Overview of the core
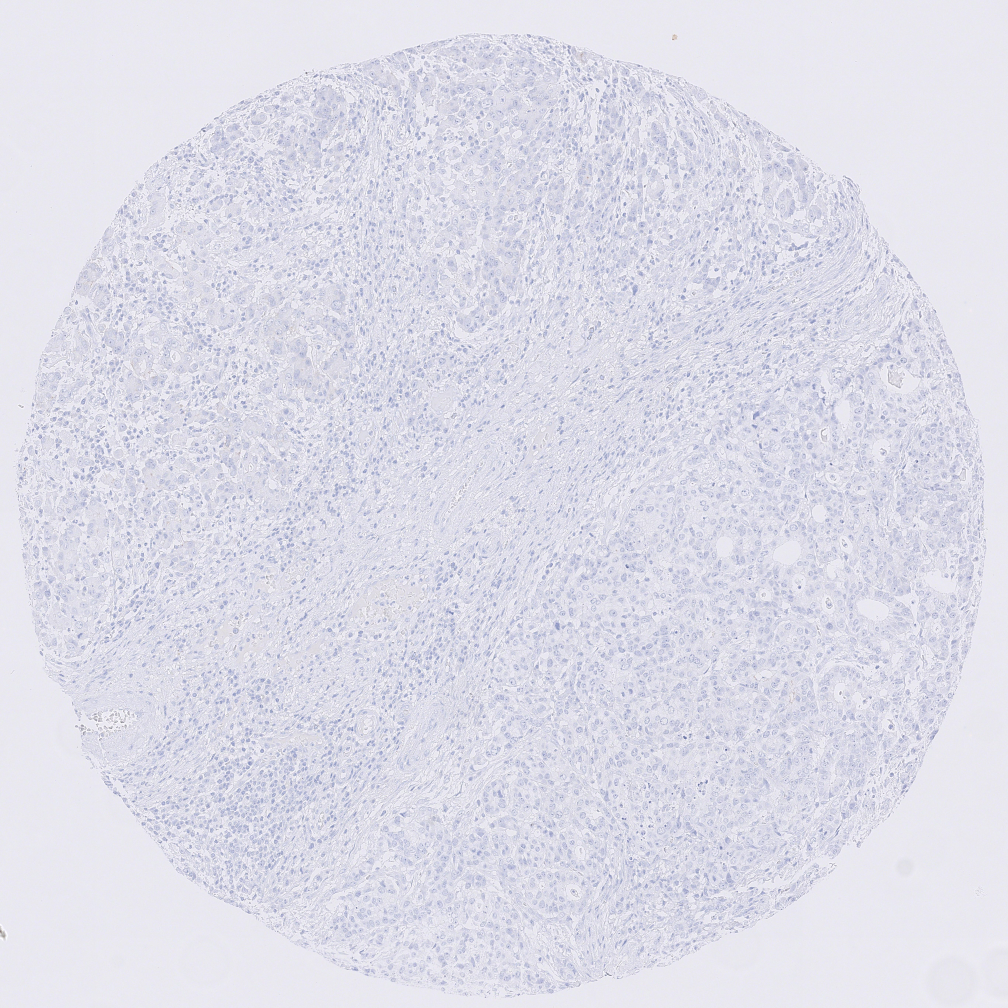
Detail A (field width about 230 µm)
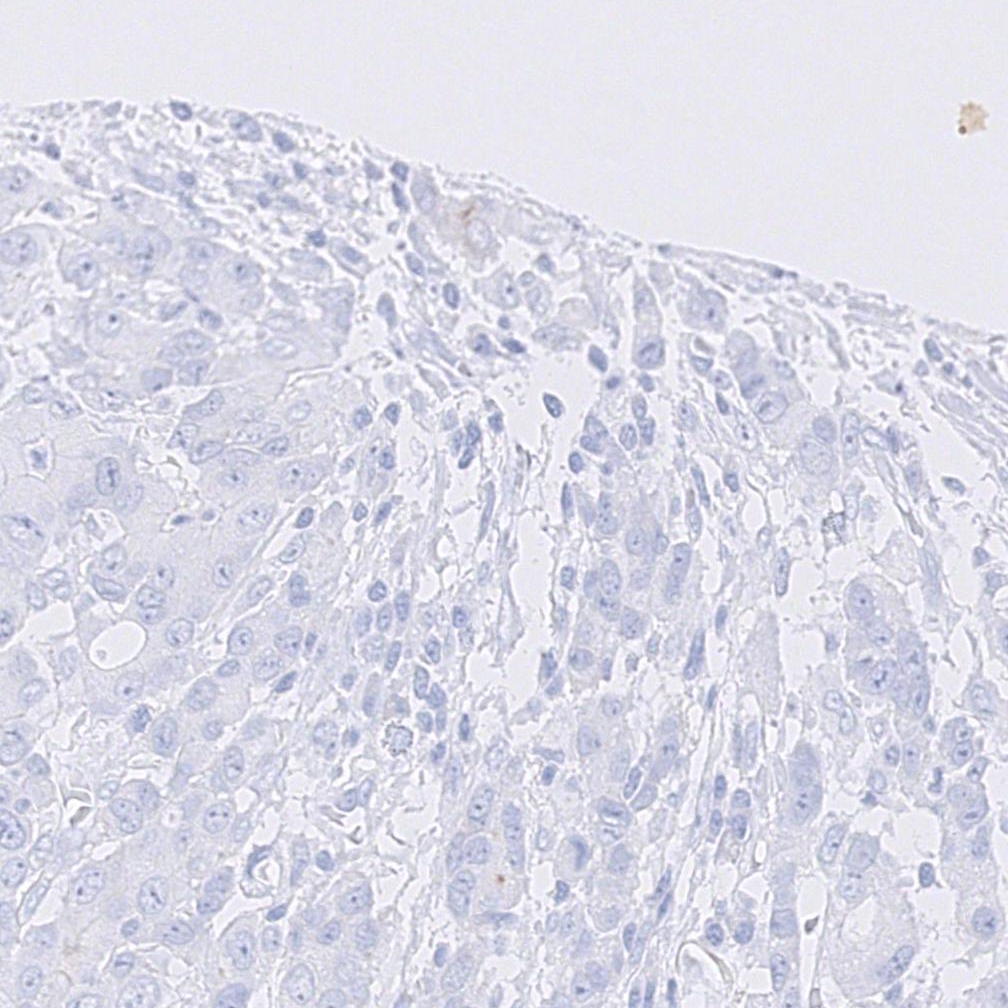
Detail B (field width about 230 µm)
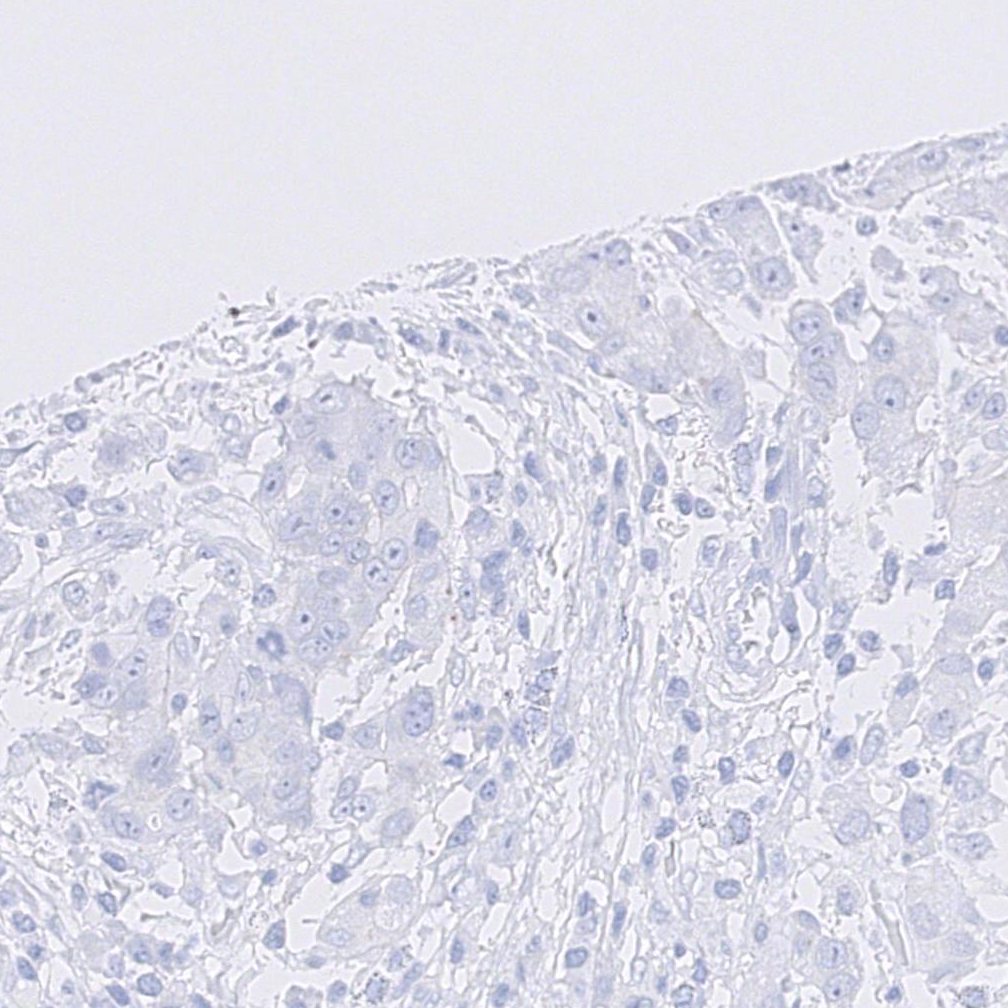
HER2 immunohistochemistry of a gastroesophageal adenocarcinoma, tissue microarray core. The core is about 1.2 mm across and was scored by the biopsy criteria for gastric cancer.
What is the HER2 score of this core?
Score 1+, which is negative.